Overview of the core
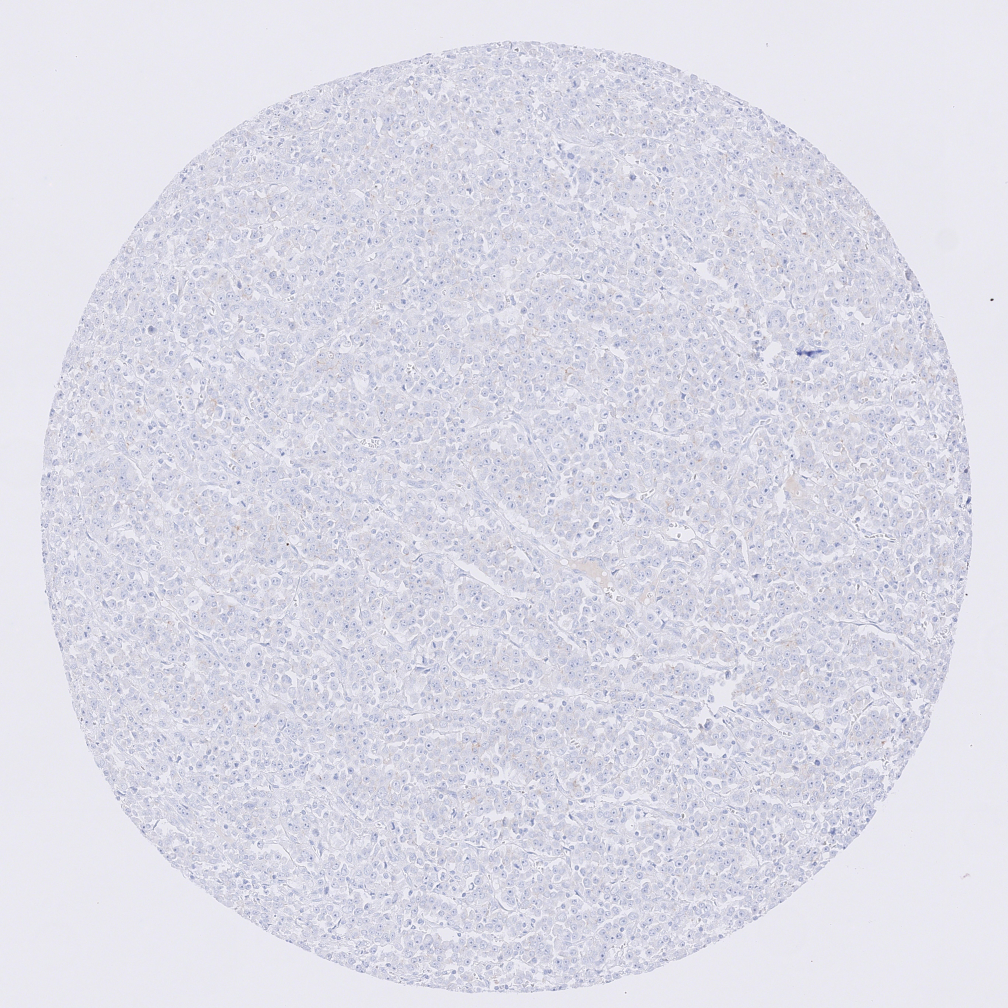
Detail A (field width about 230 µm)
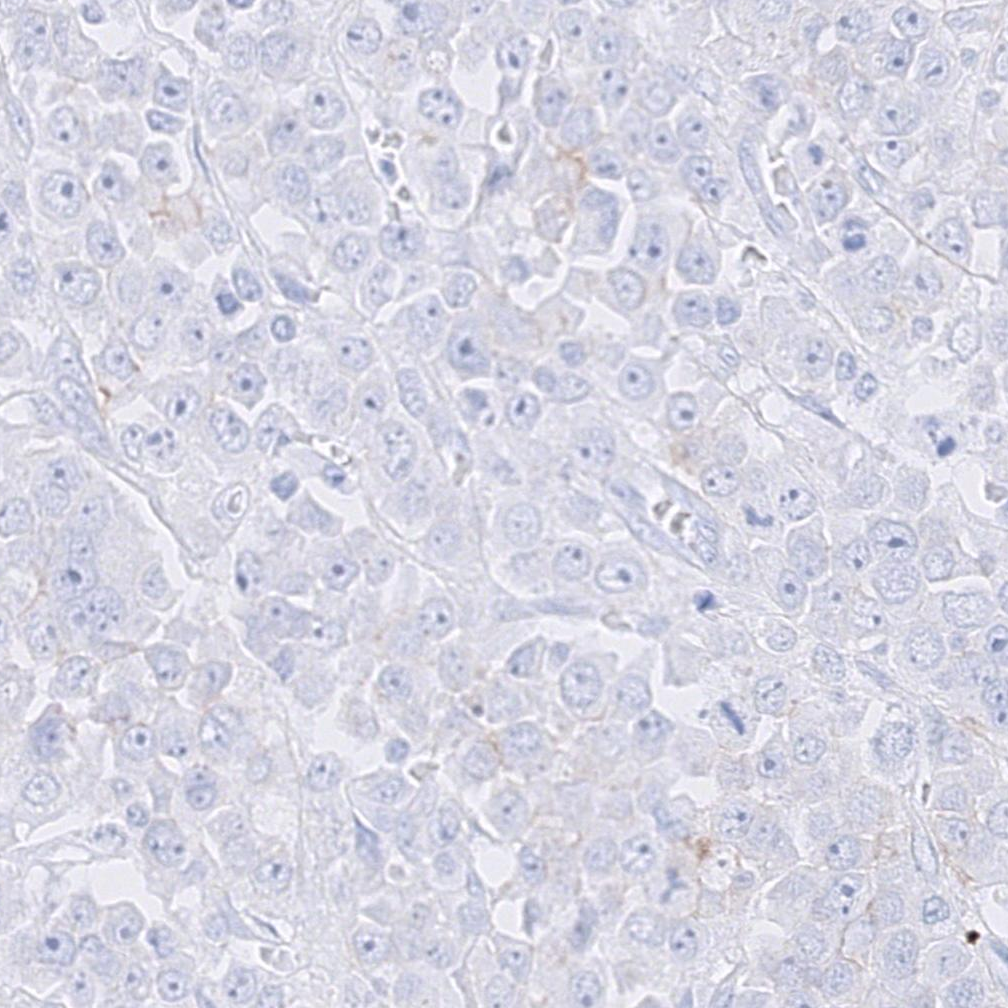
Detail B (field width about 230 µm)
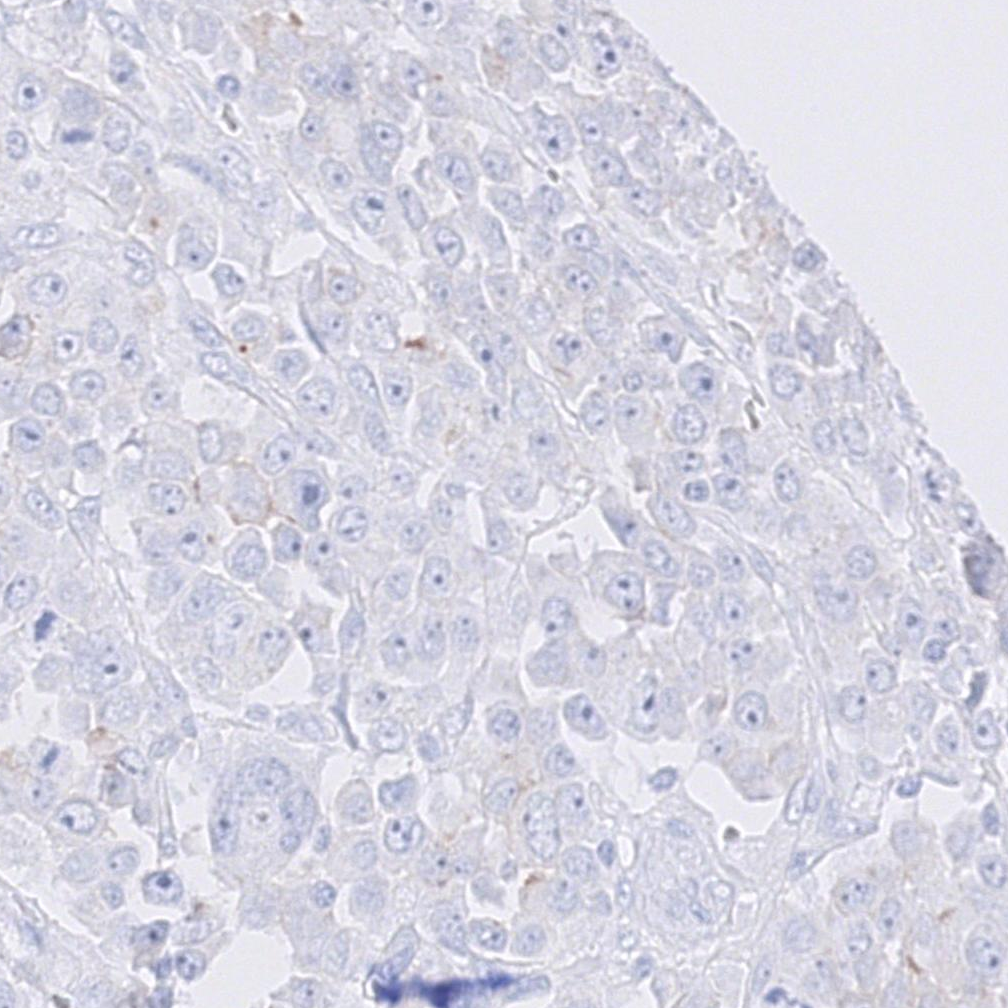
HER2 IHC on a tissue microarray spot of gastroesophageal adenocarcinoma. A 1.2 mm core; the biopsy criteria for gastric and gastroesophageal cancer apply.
HER2 score 0, negative.